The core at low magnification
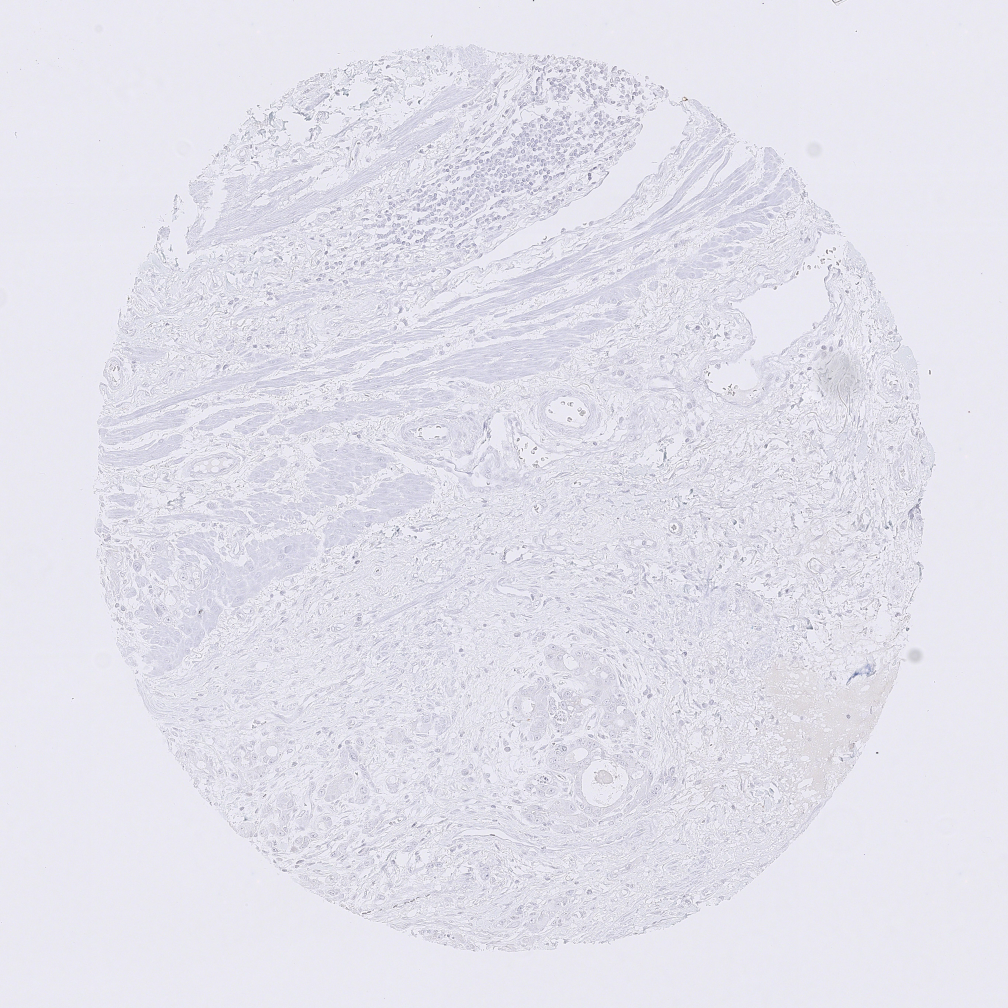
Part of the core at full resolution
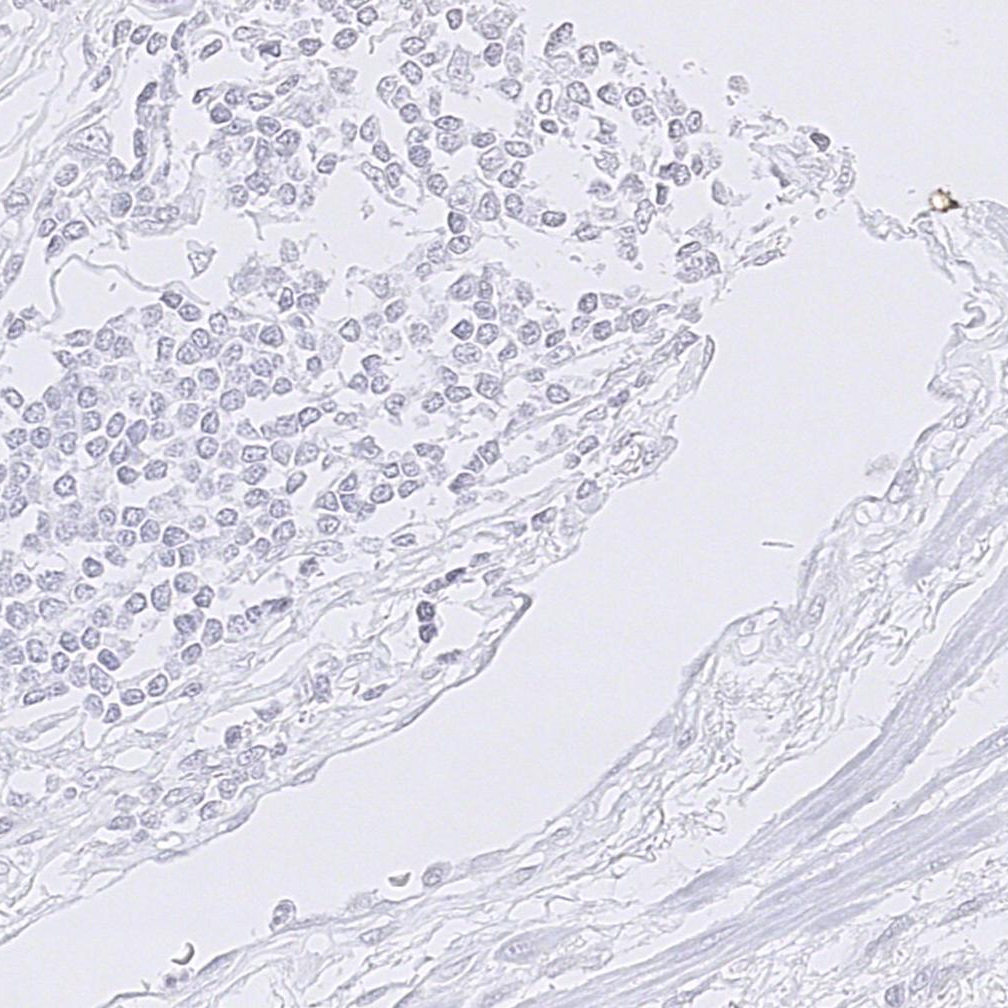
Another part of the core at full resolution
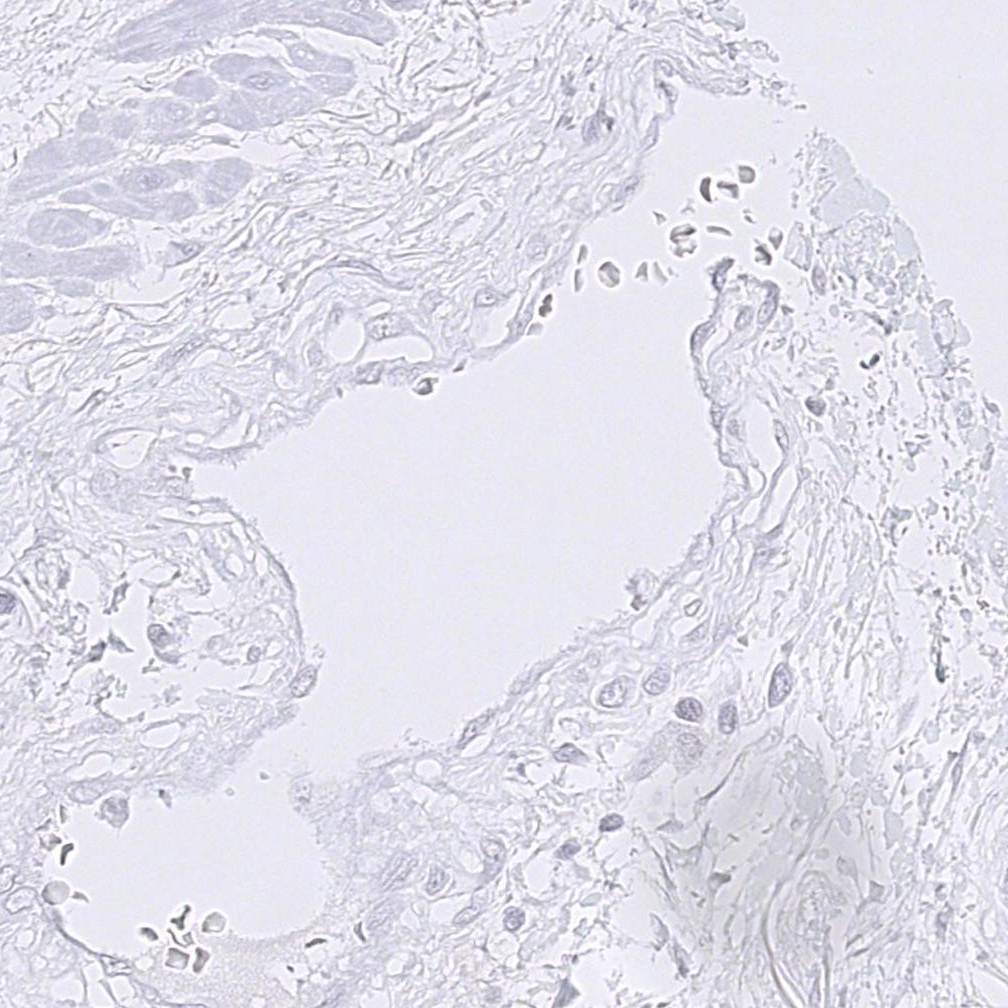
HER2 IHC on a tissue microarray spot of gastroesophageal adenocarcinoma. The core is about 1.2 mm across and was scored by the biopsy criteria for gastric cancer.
IHC score 0, negative.